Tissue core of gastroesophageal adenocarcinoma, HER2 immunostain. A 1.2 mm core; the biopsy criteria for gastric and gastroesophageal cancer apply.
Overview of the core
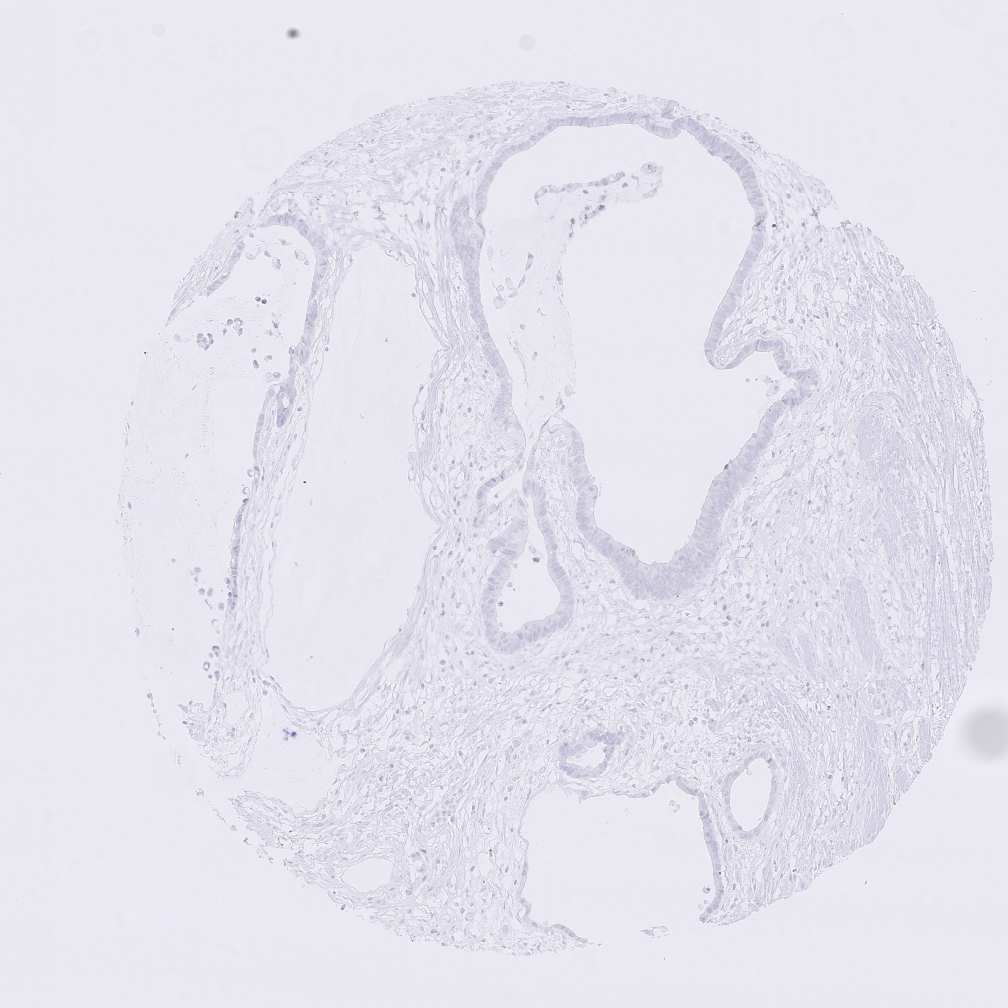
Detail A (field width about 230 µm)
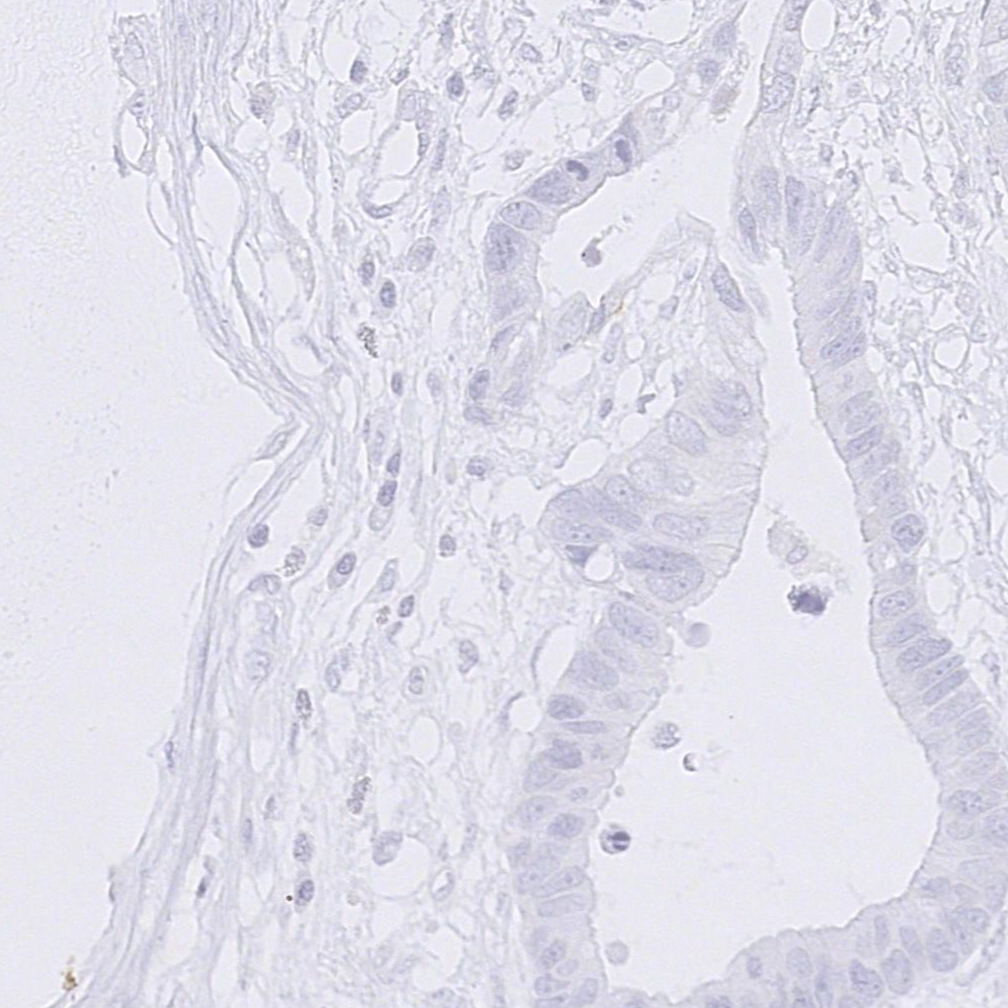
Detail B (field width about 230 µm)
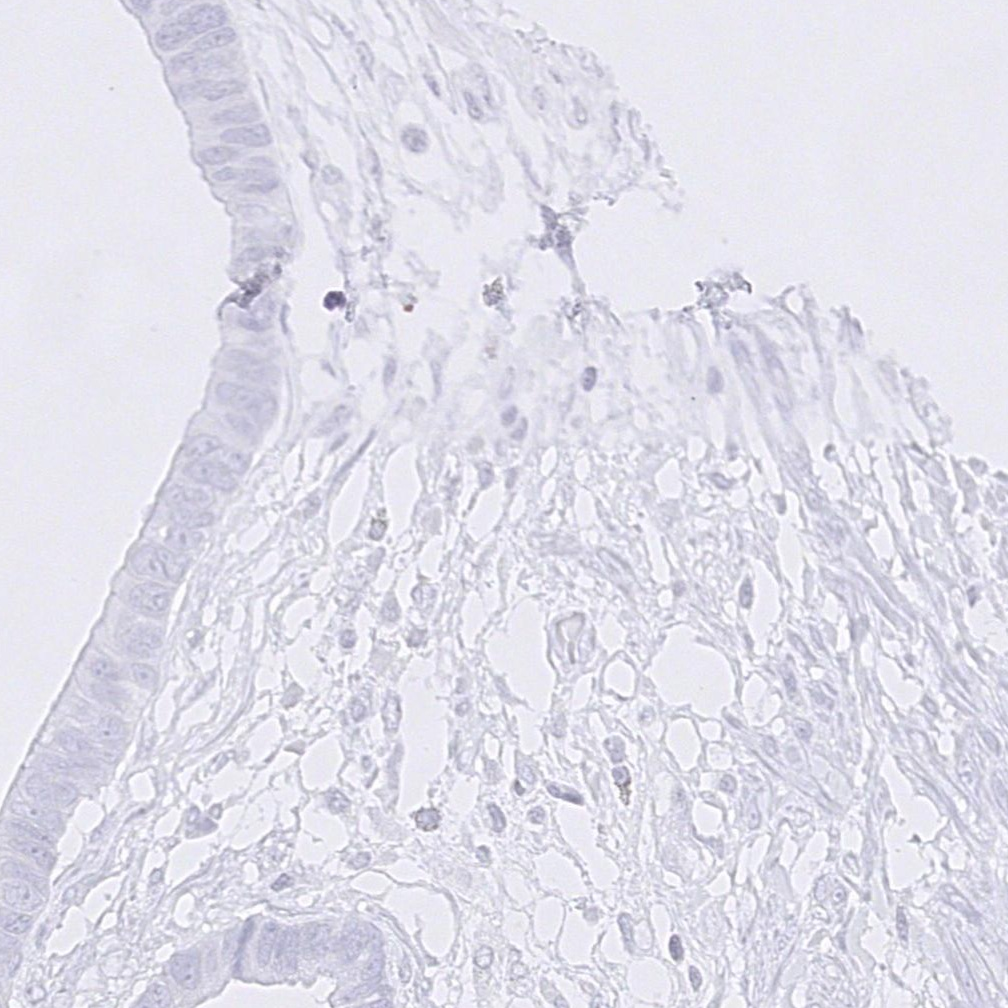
HER2 score 0, defined as no membrane staining, or staining in fewer than 5 tumor cells. The result is negative.